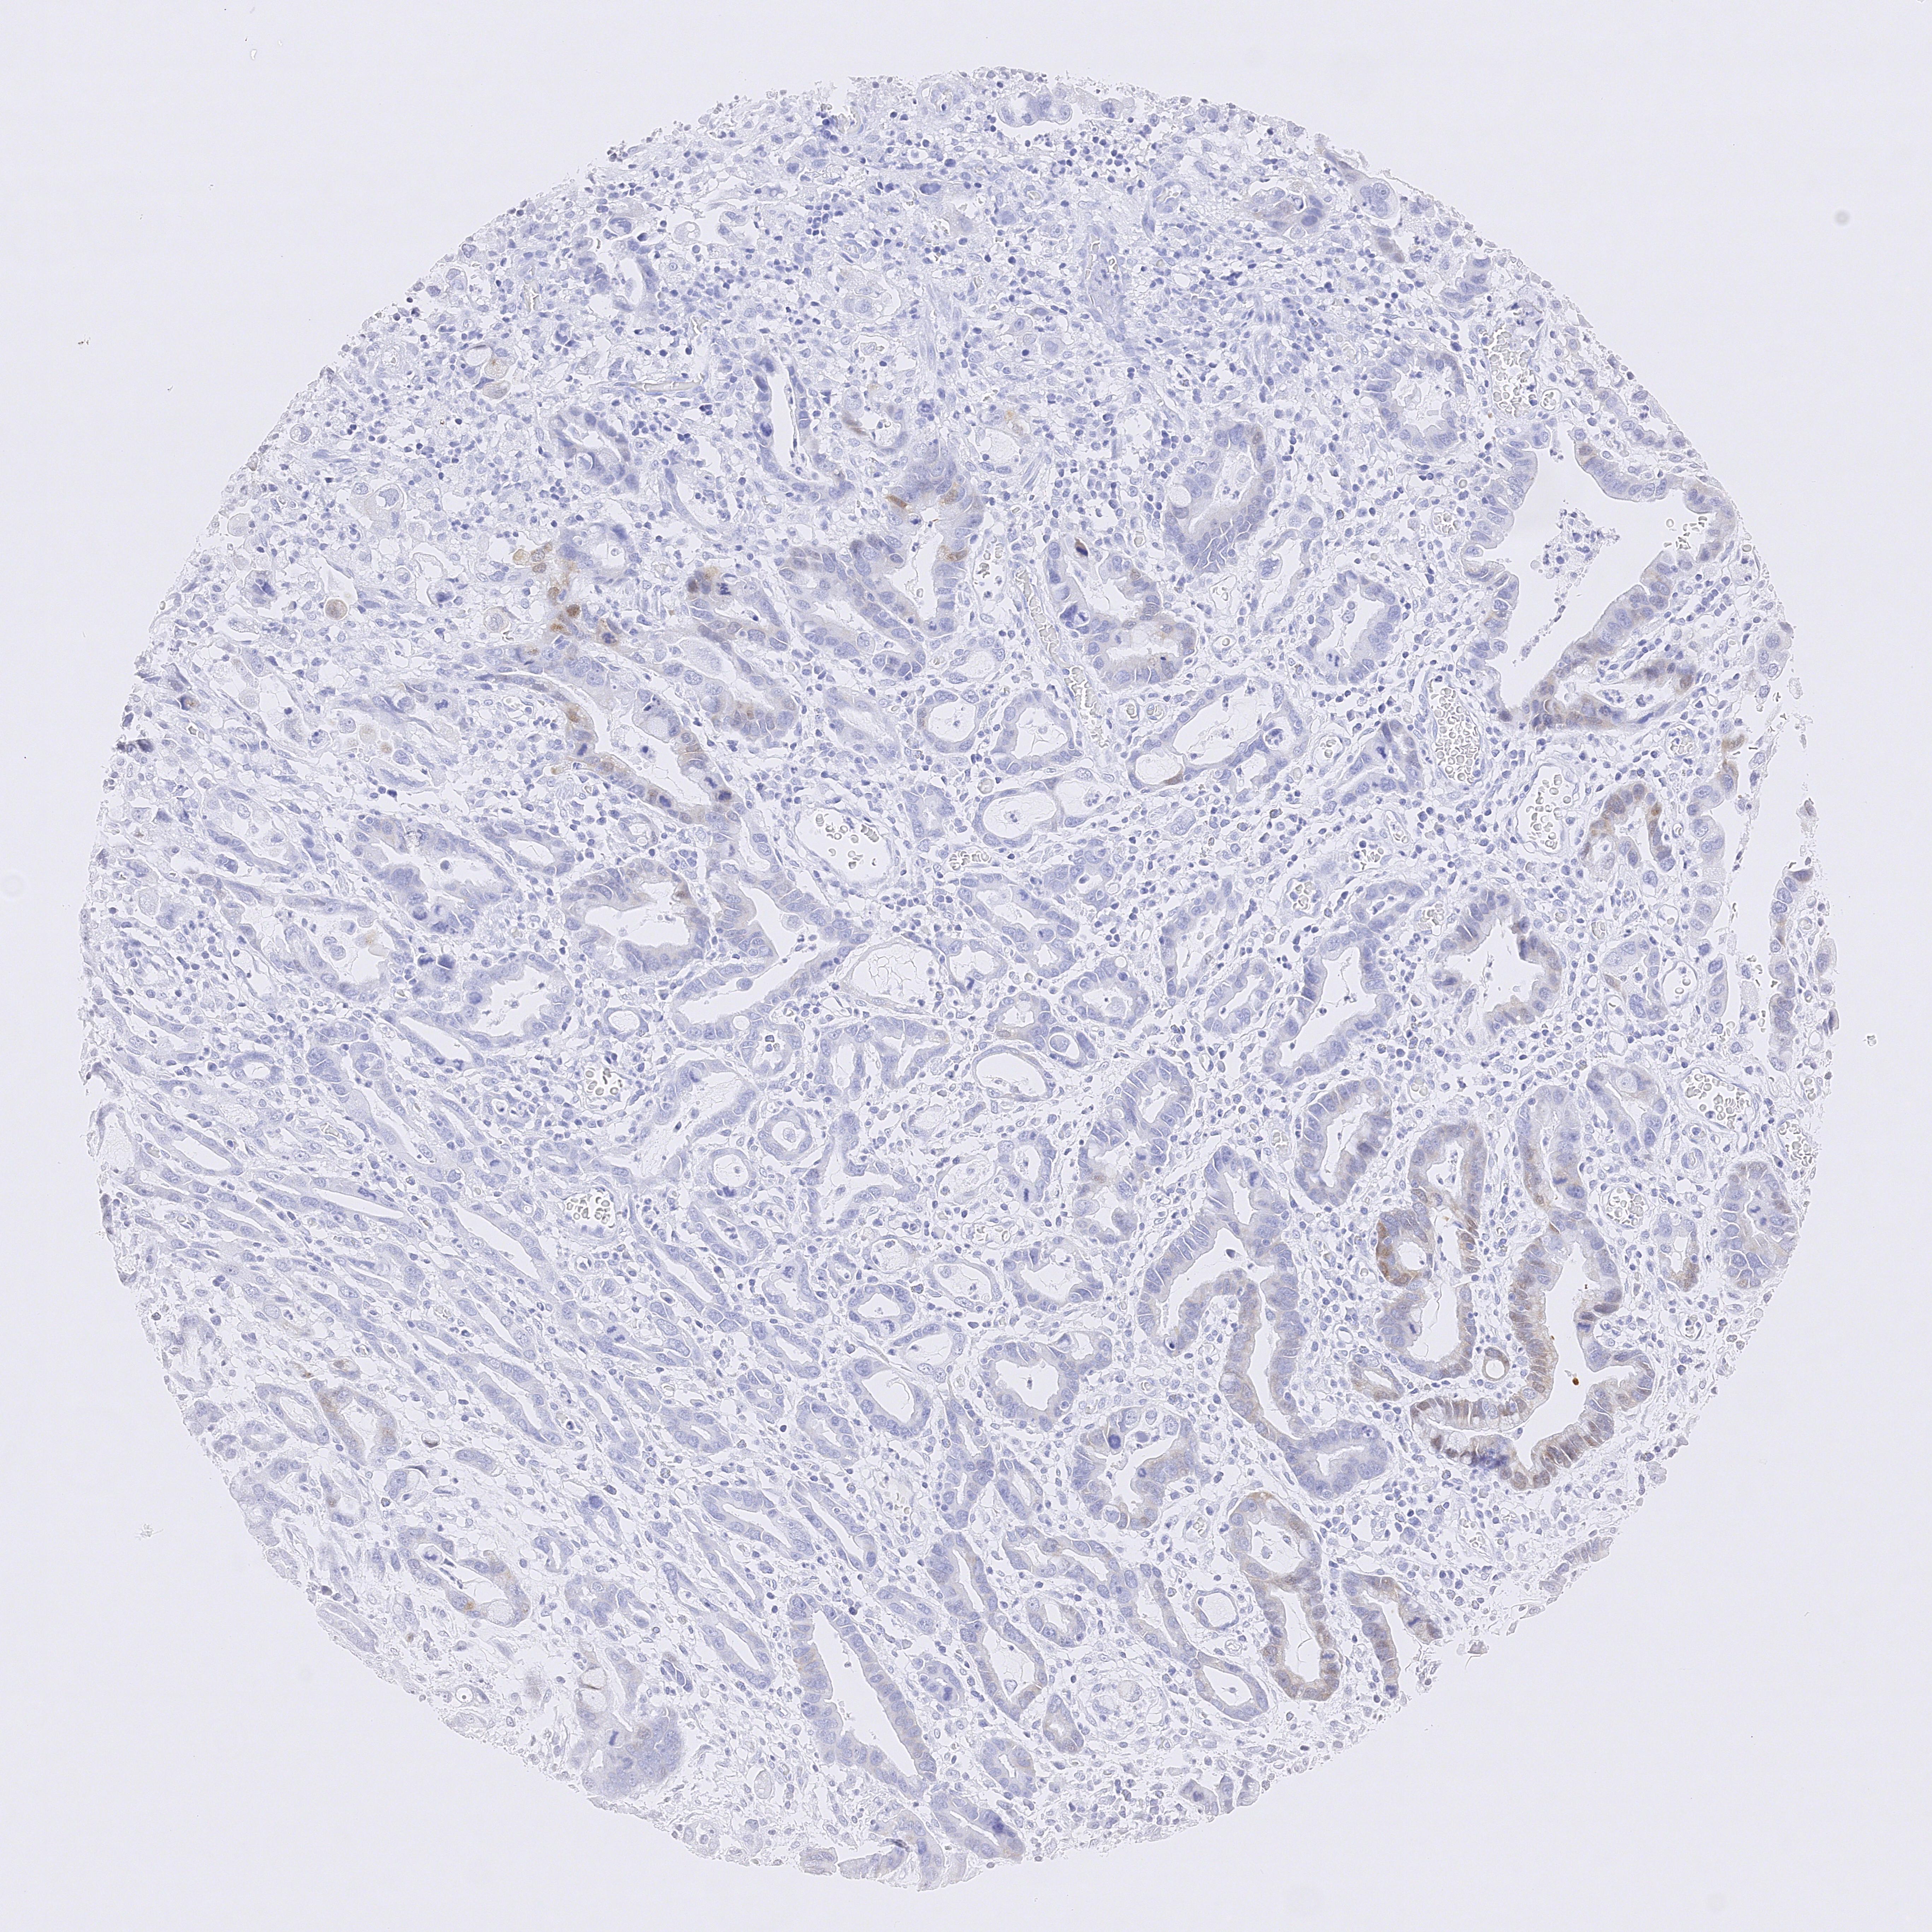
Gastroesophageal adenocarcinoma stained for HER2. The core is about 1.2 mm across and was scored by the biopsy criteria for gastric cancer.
{"her2_score": "0", "interpretation": "negative"}